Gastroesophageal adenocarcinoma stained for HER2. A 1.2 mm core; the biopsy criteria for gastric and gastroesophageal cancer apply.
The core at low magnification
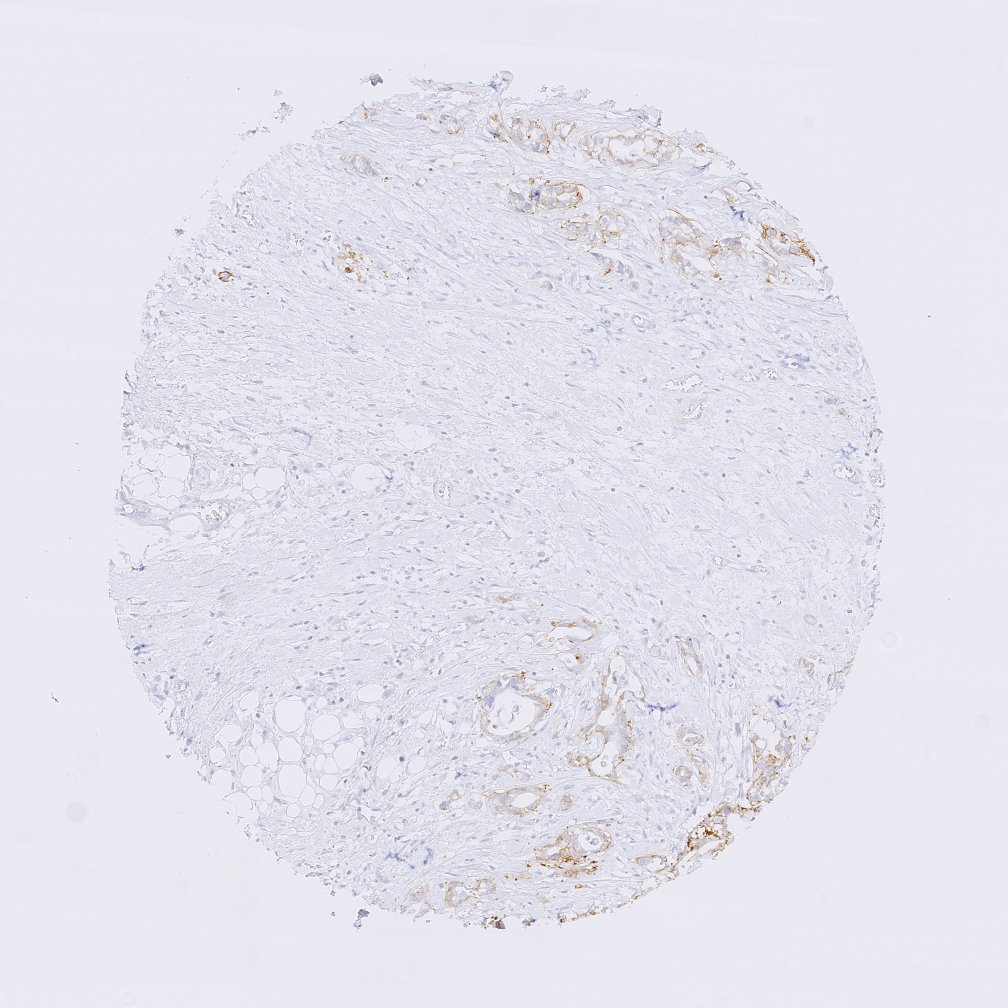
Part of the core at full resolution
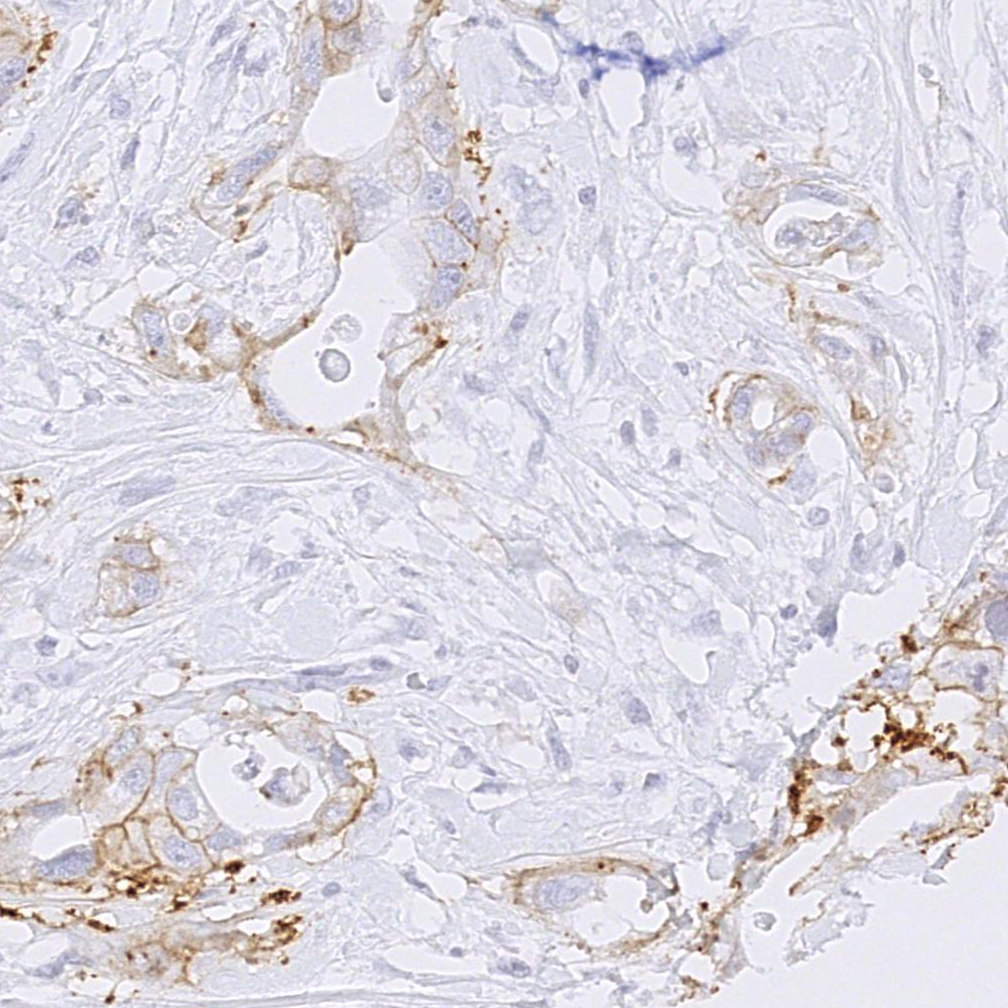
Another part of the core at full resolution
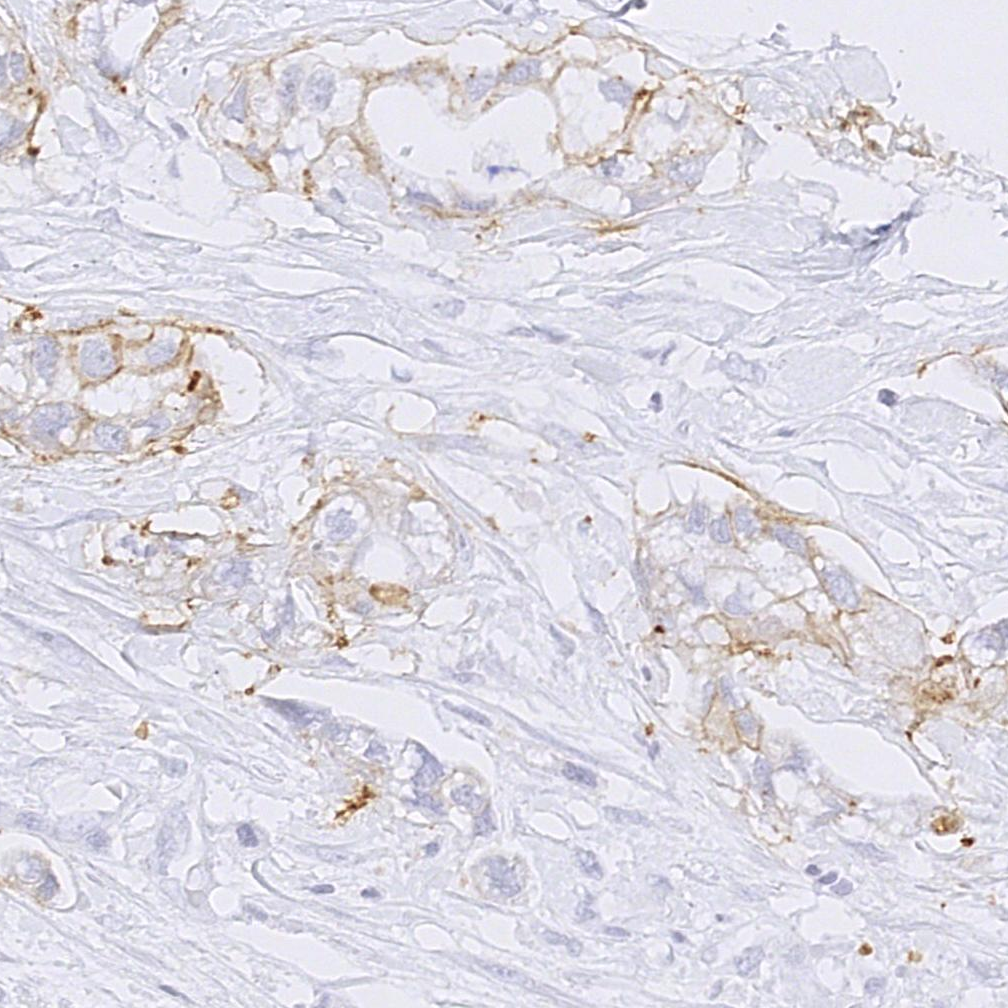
{"her2_ihc_score": "1+", "interpretation": "negative"}